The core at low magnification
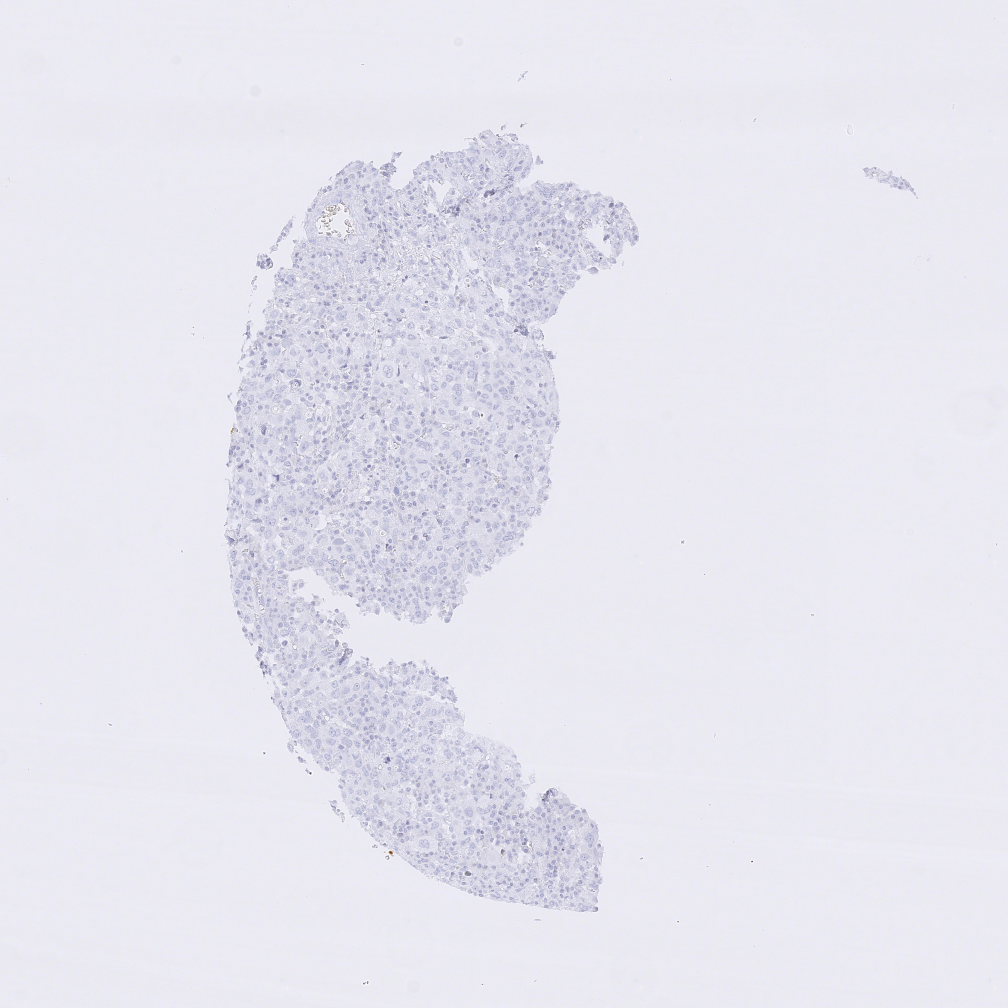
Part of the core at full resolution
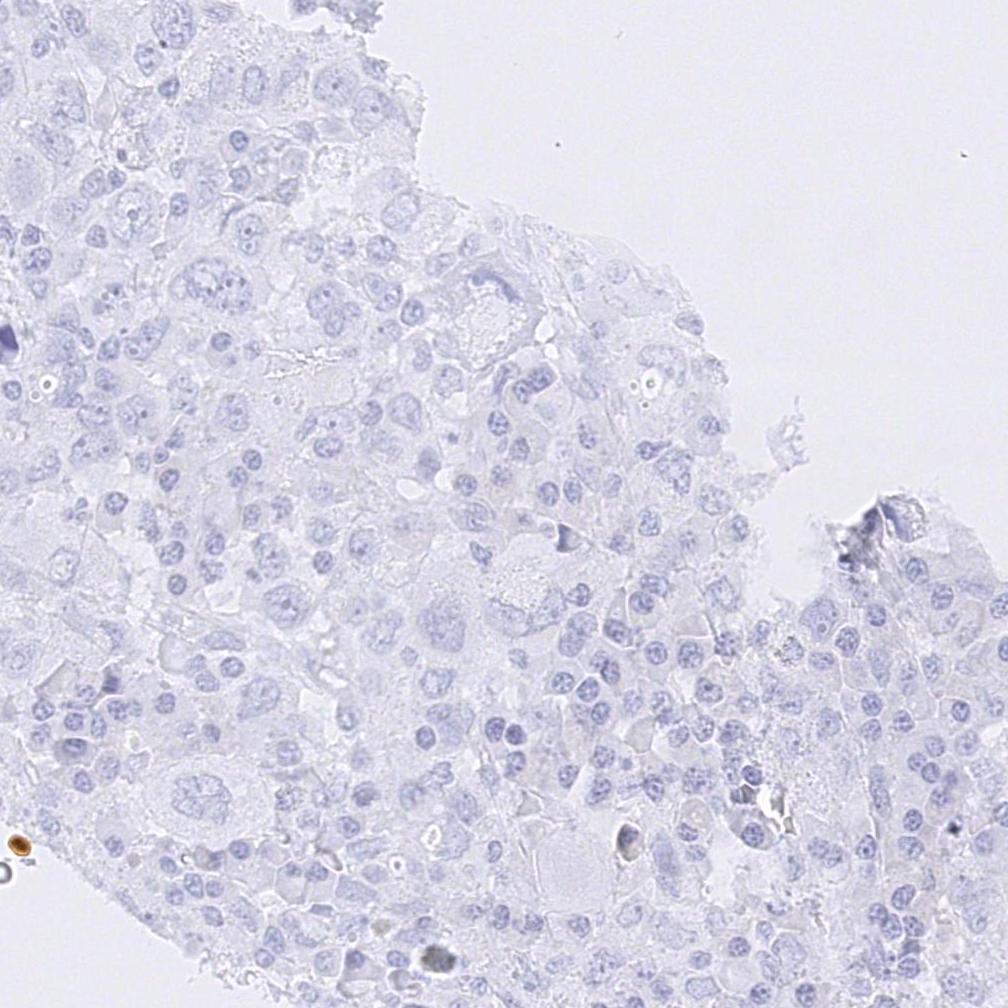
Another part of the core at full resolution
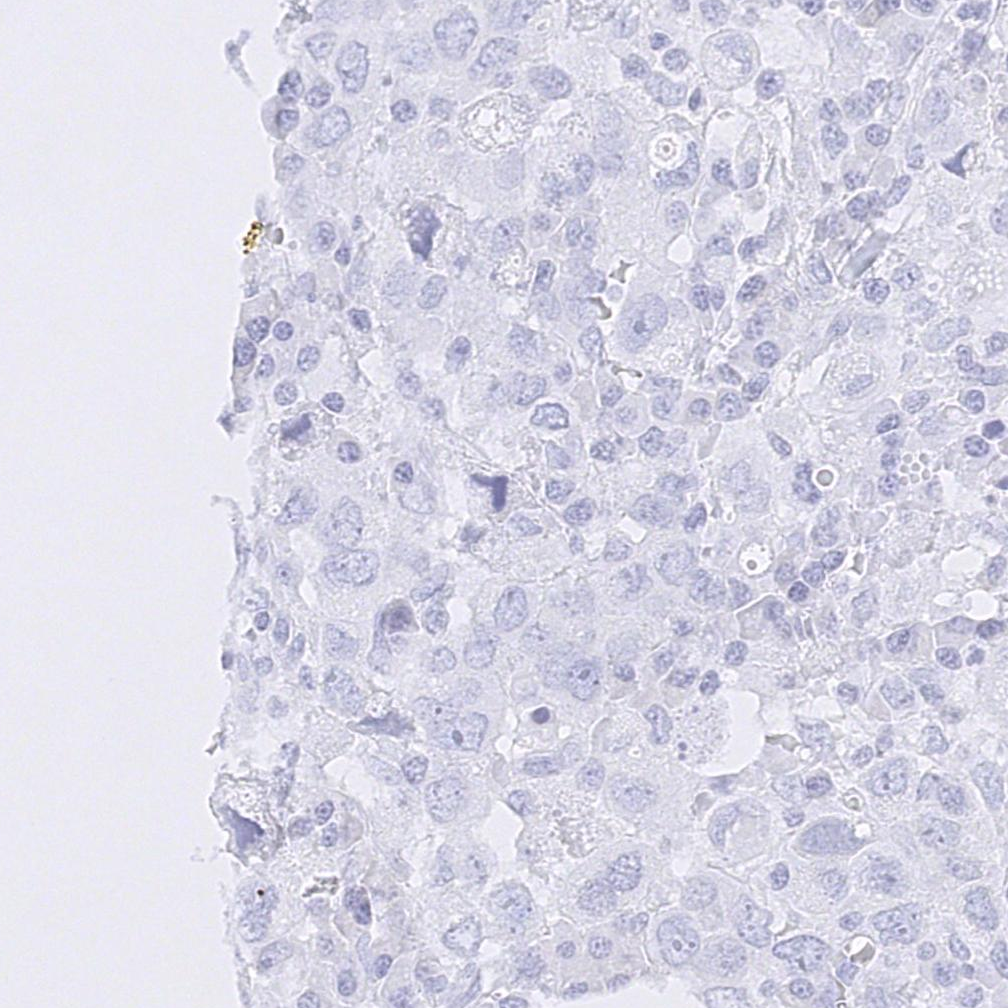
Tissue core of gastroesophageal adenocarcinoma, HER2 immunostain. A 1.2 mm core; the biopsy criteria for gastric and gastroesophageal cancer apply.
HER2 score 0, defined as no membrane staining, or staining in fewer than 5 tumor cells. The result is negative.